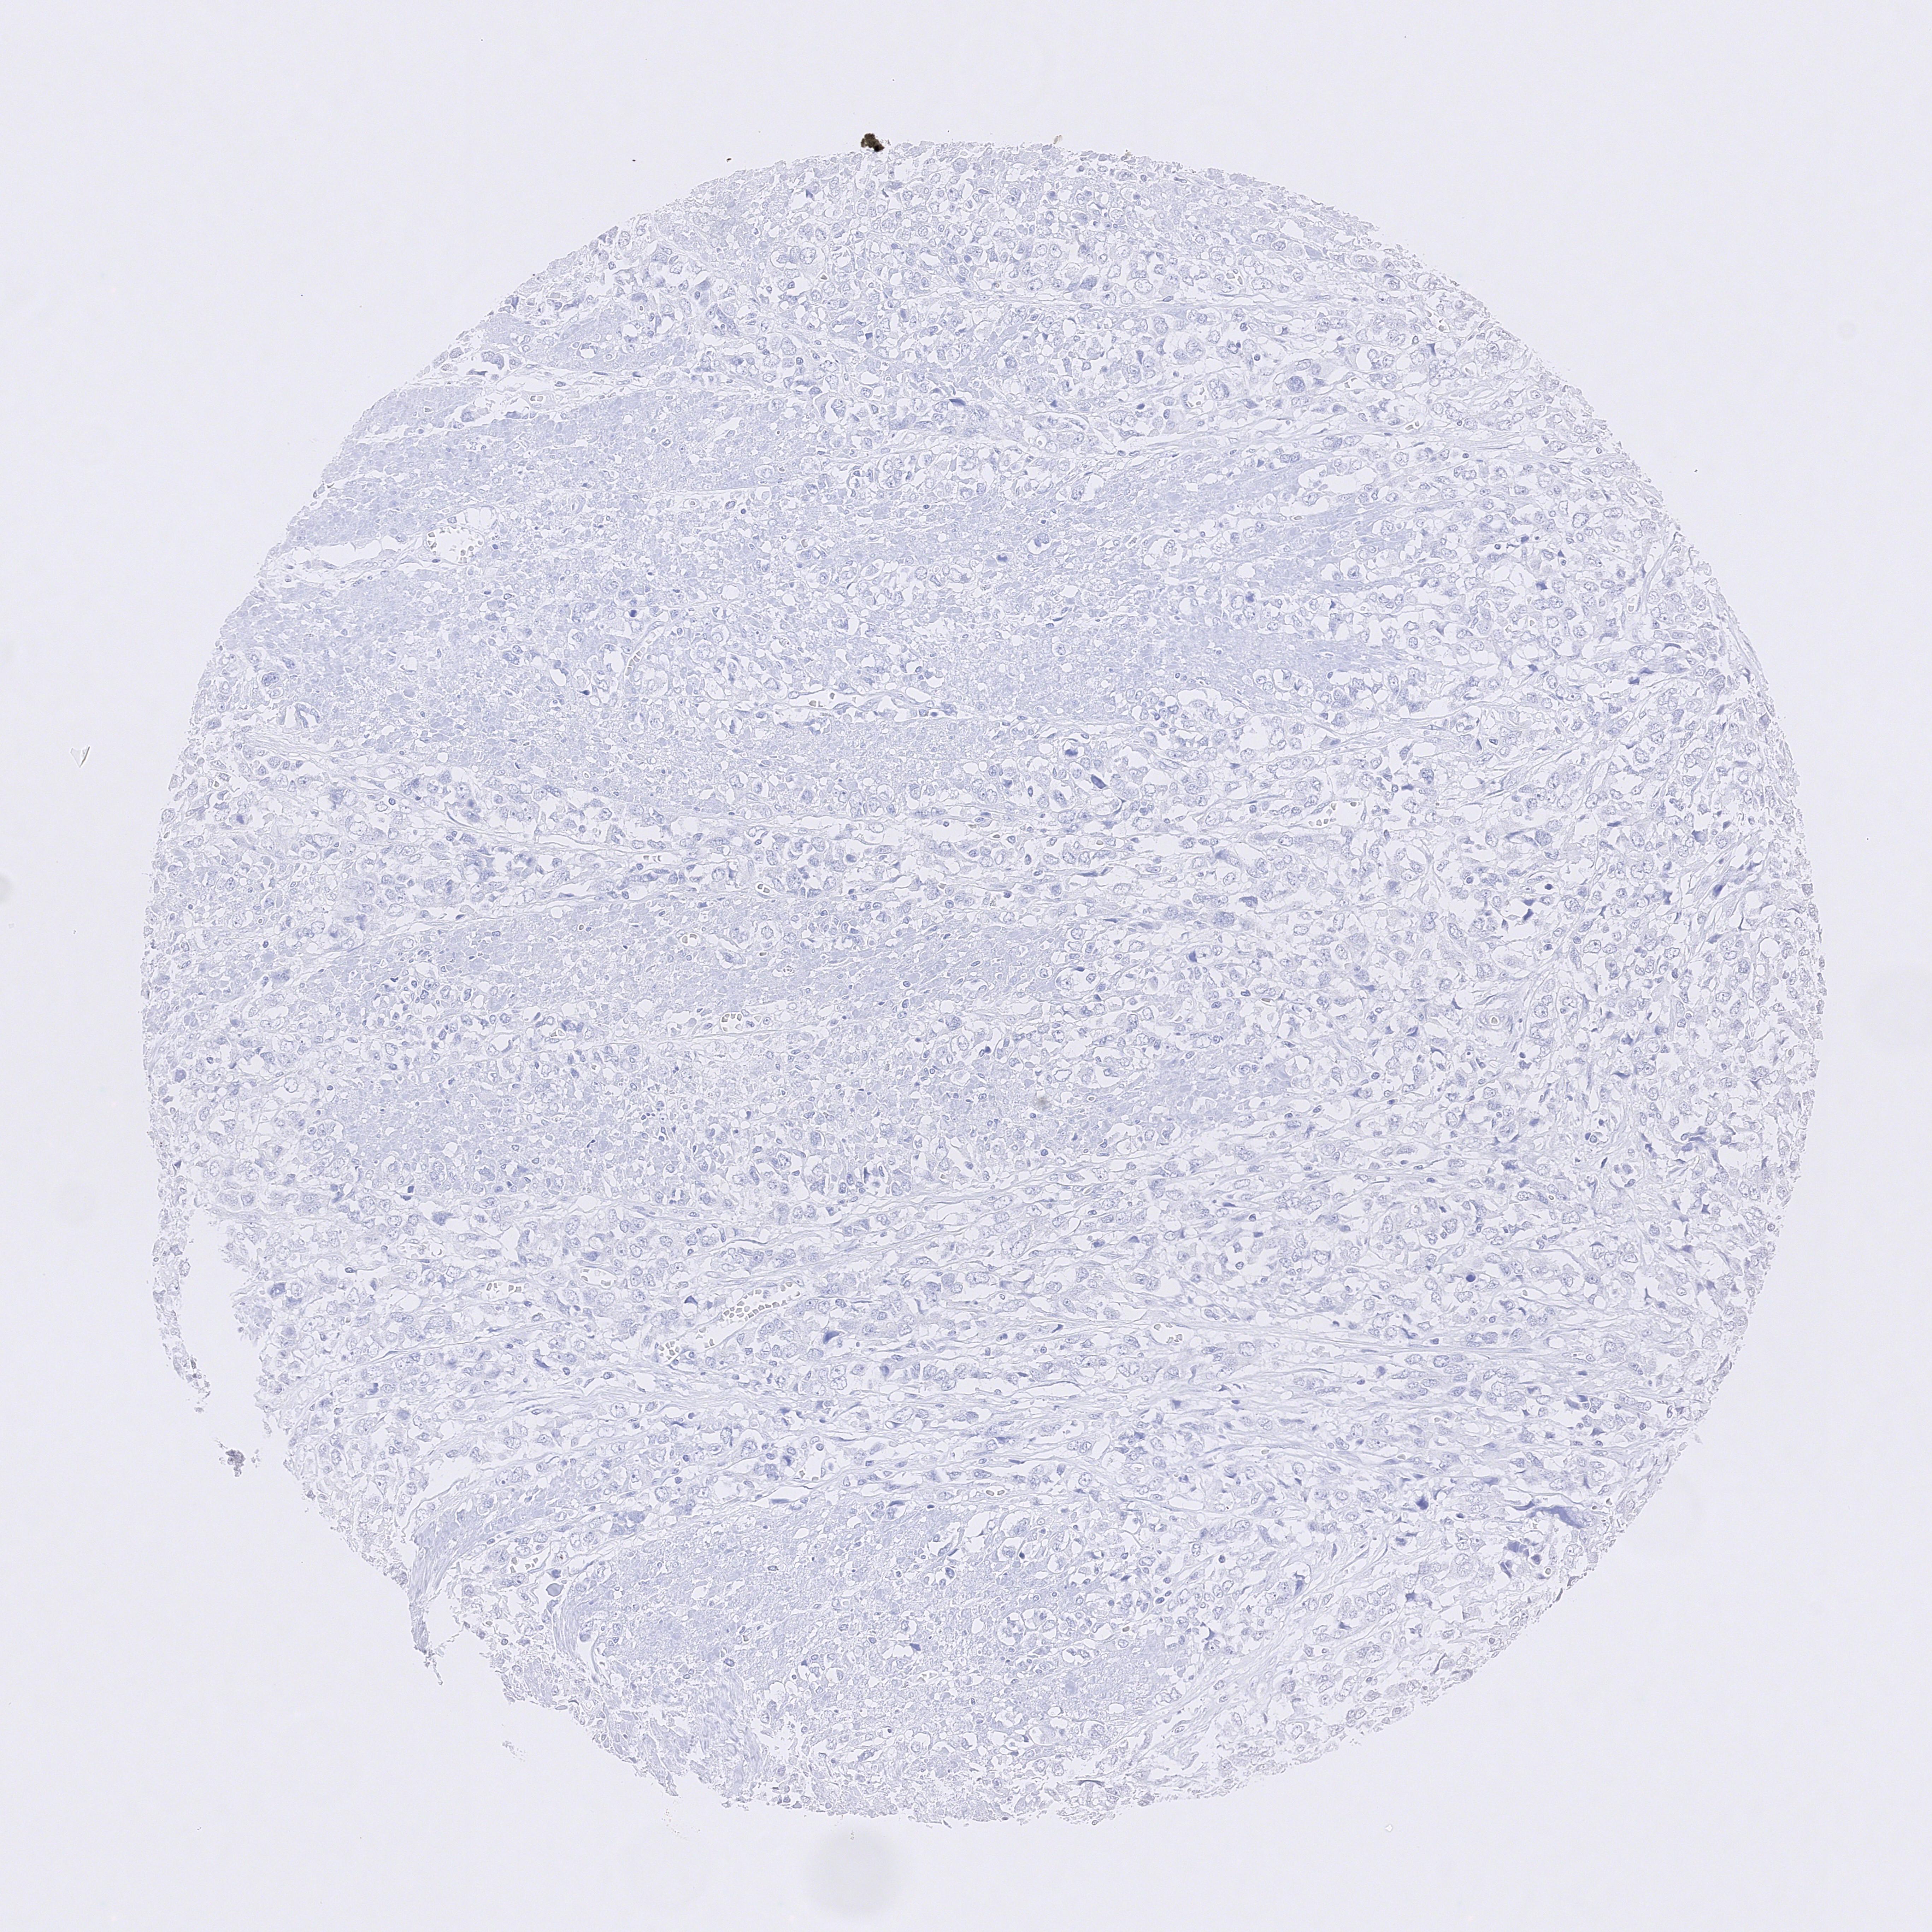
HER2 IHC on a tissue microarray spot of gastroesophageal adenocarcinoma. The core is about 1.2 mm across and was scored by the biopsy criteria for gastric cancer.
HER2 IHC score: 0
Interpretation: negative